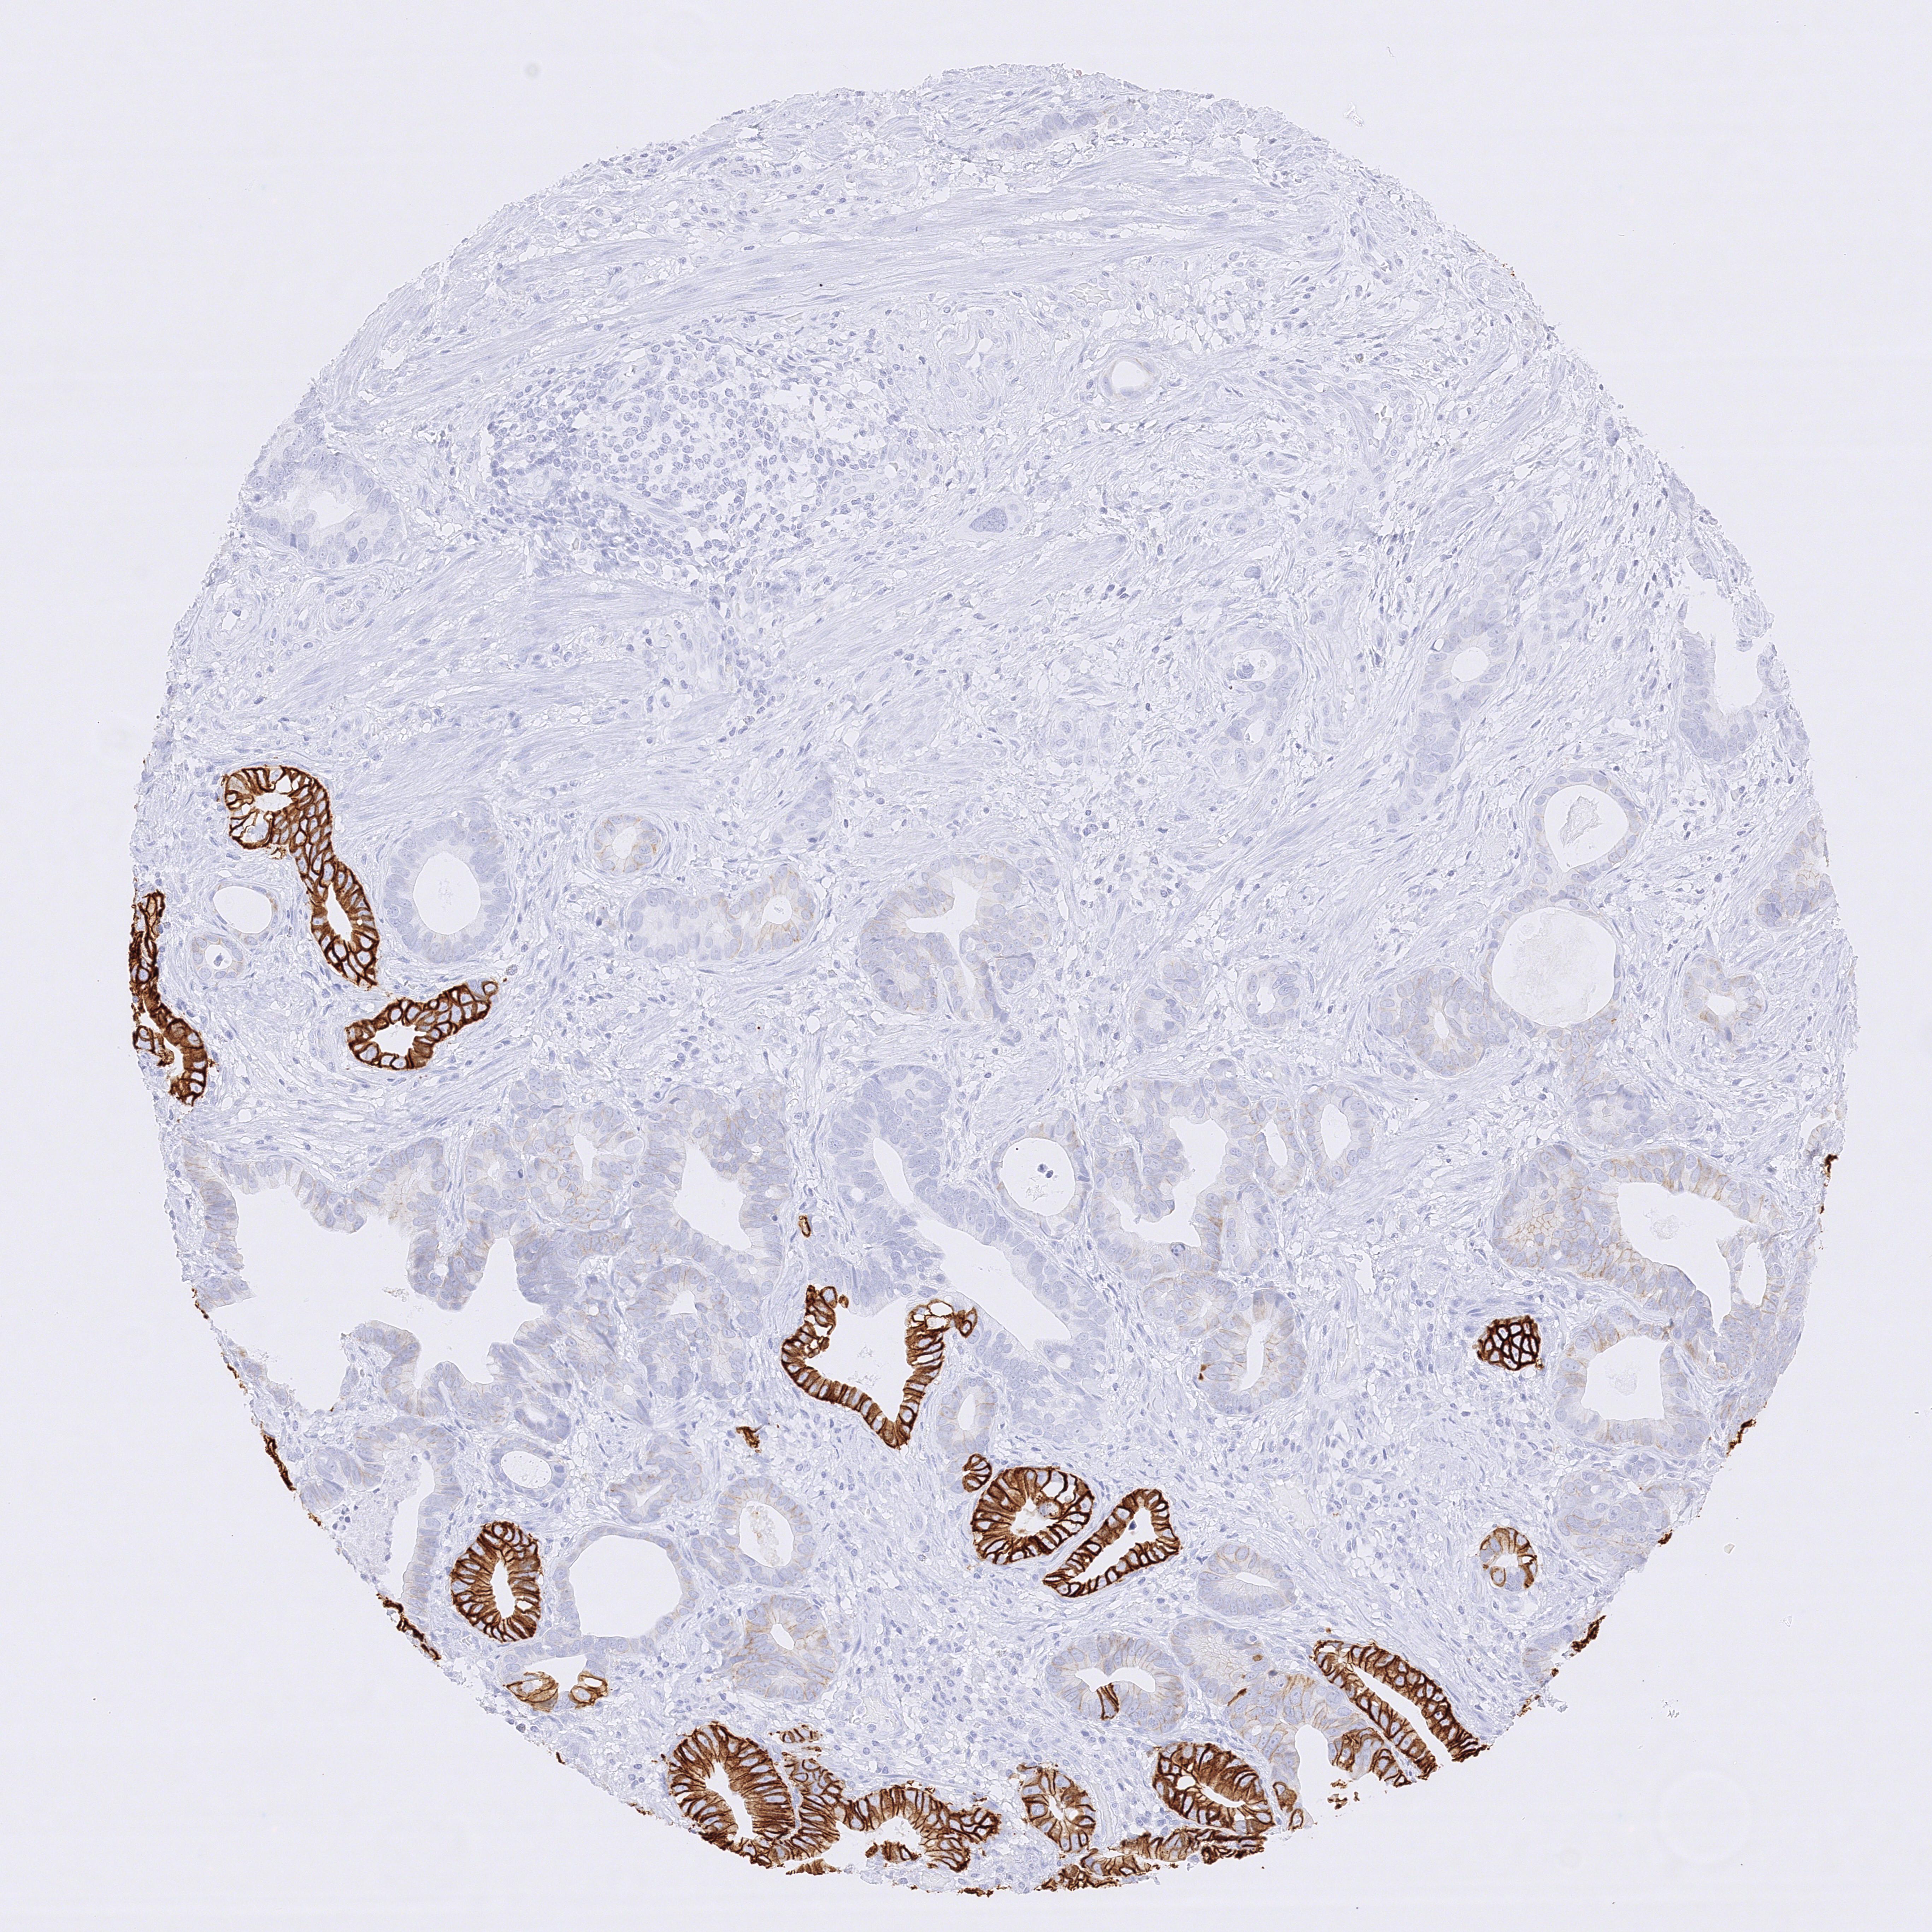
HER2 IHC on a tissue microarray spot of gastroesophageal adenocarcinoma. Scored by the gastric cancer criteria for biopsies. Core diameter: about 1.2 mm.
IHC score 3+, positive.